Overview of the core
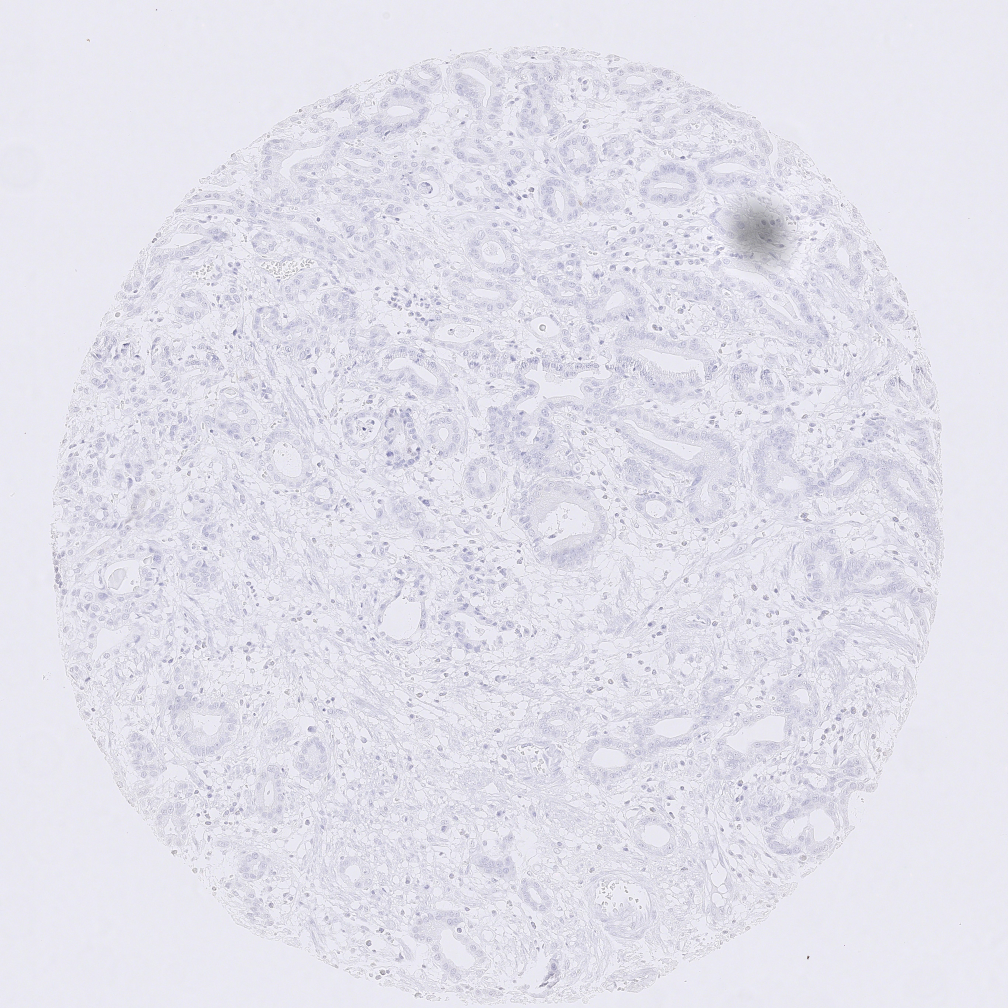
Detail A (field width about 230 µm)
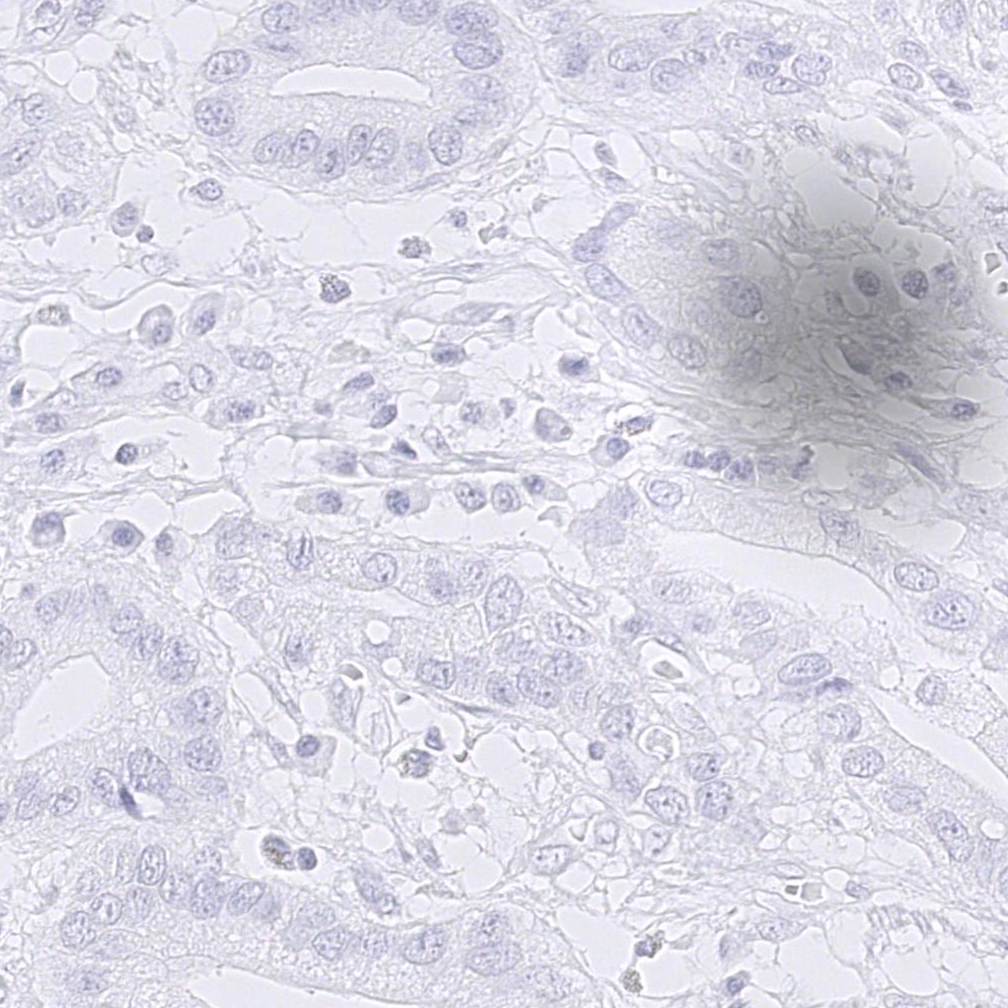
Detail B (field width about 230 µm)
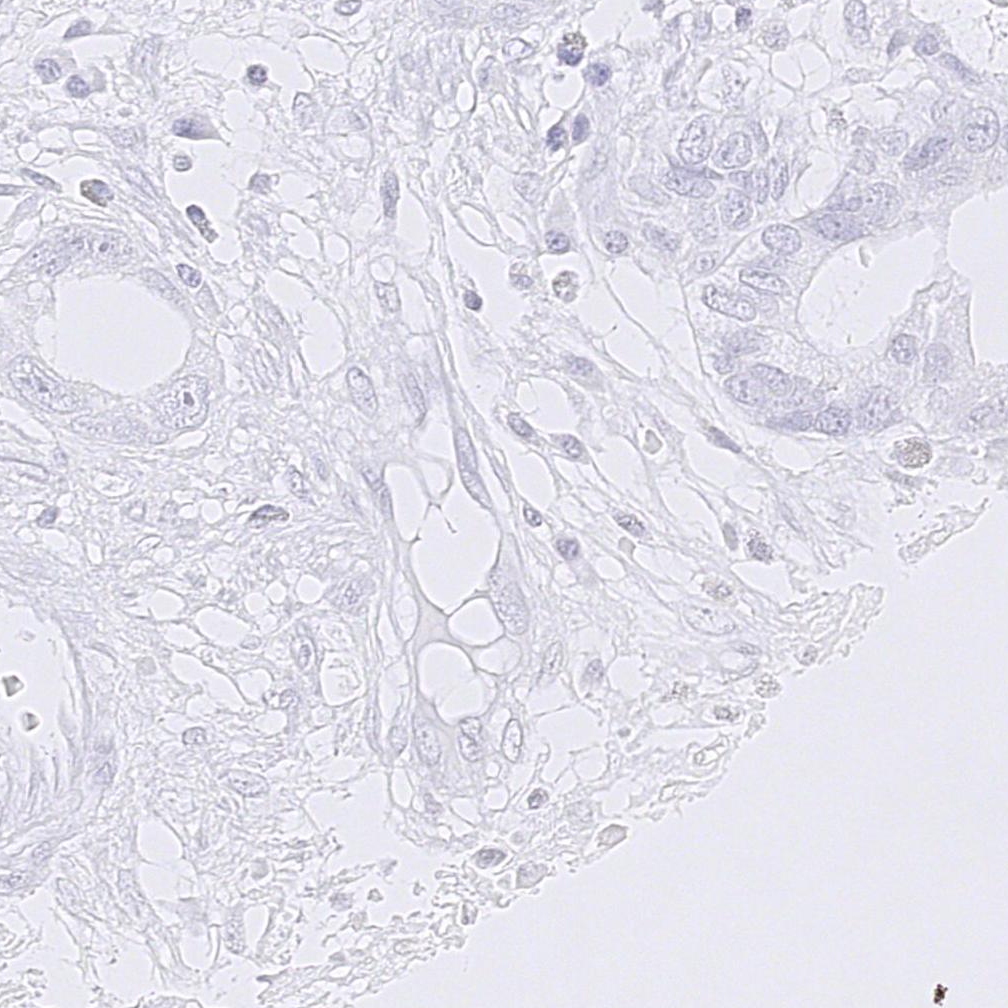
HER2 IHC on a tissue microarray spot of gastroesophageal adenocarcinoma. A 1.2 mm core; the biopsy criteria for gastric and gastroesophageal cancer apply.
HER2 score: 0
Interpretation: negative